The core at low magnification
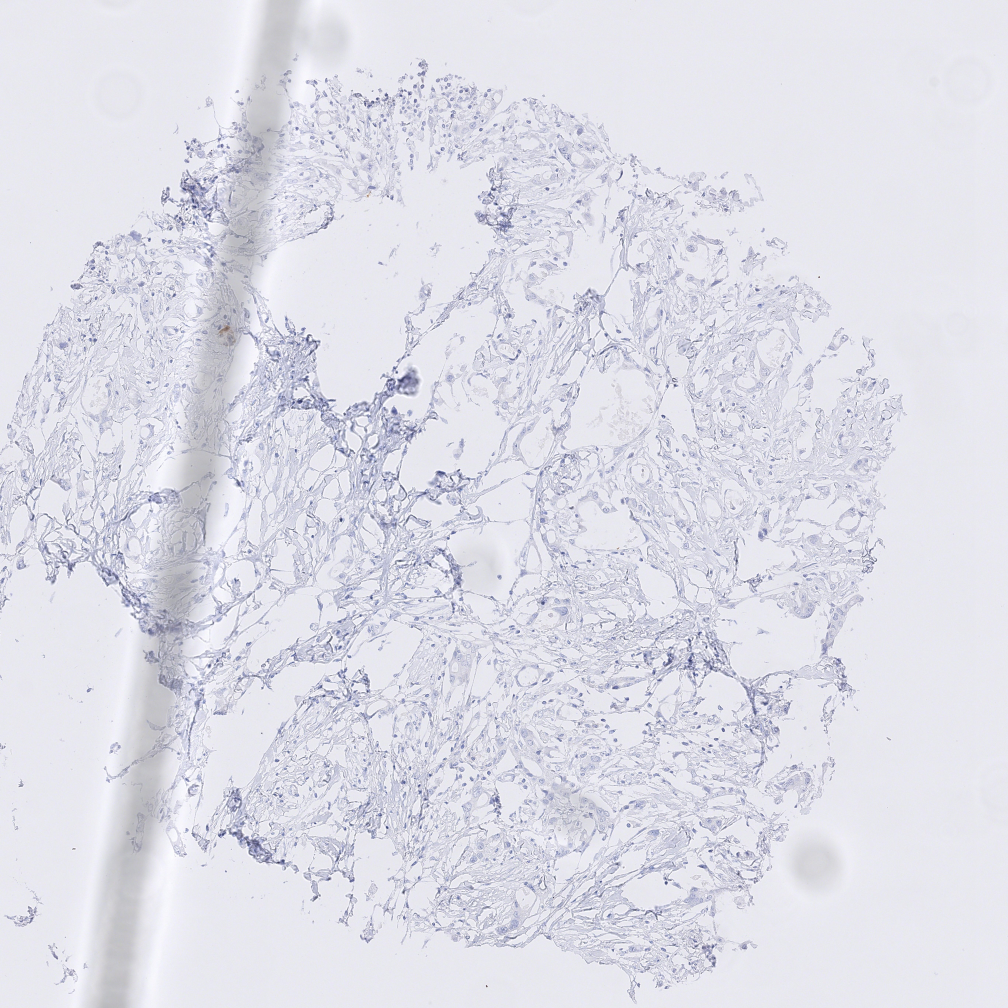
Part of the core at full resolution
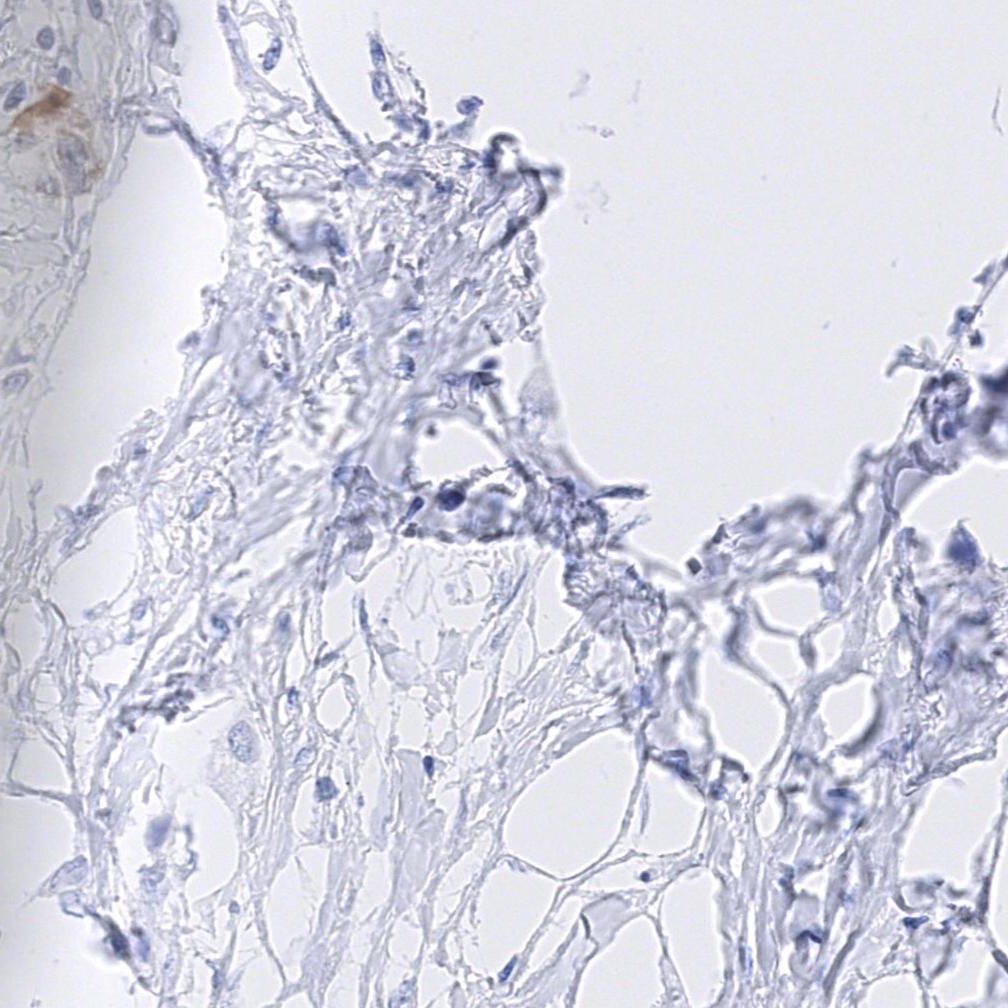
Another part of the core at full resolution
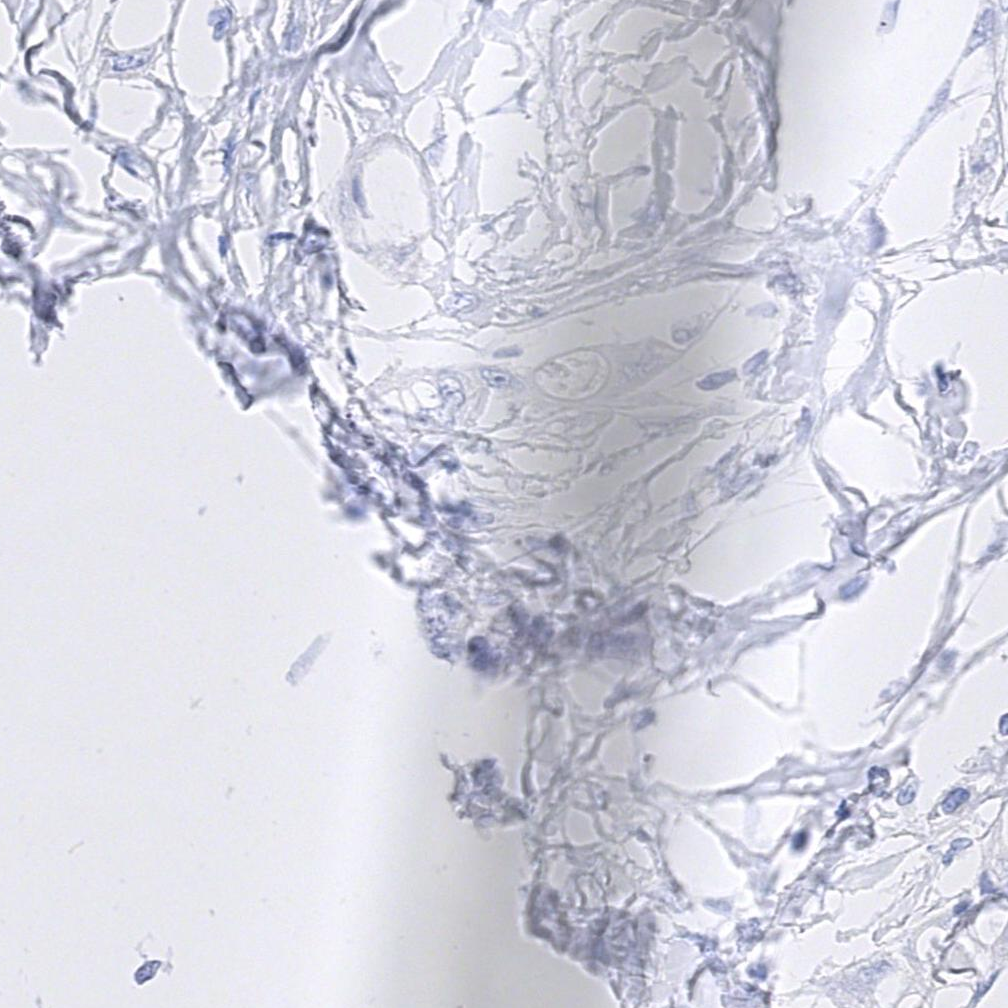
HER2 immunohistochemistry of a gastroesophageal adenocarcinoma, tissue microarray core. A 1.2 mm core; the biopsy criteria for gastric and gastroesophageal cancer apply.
The core is HER2-negative.